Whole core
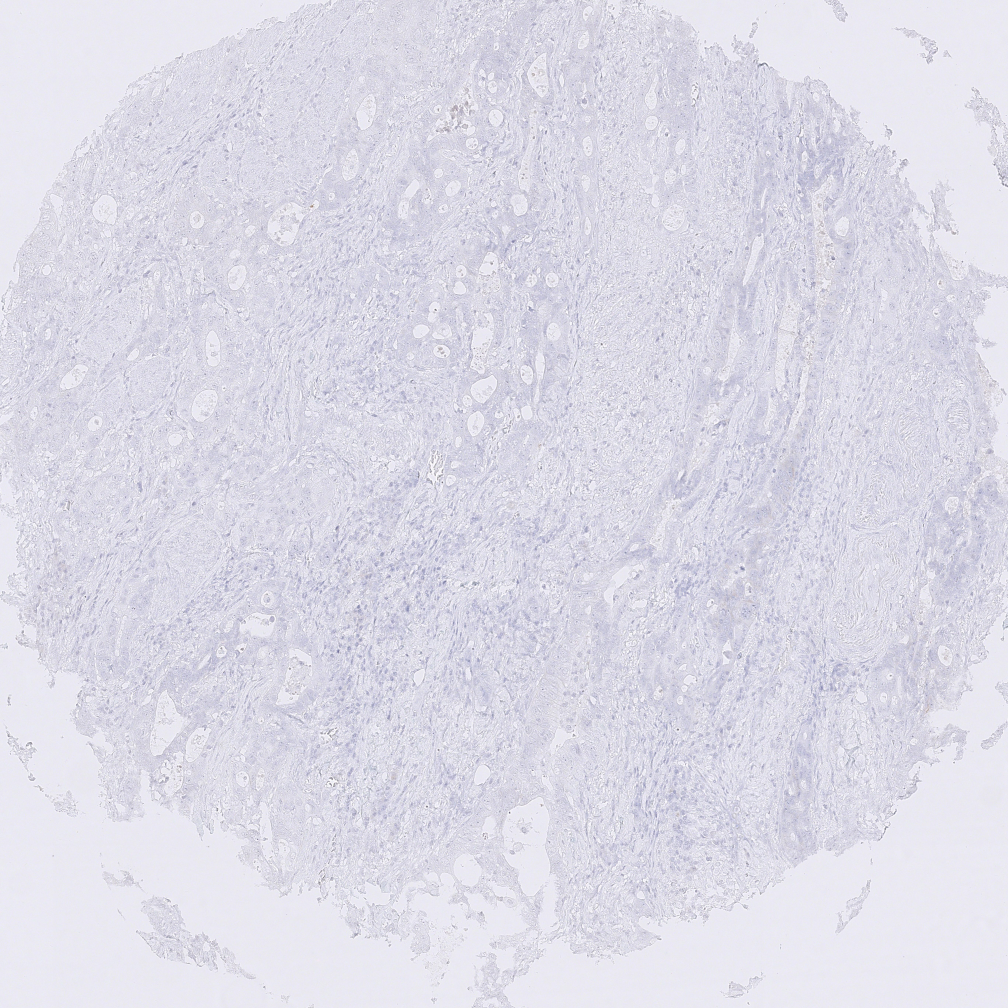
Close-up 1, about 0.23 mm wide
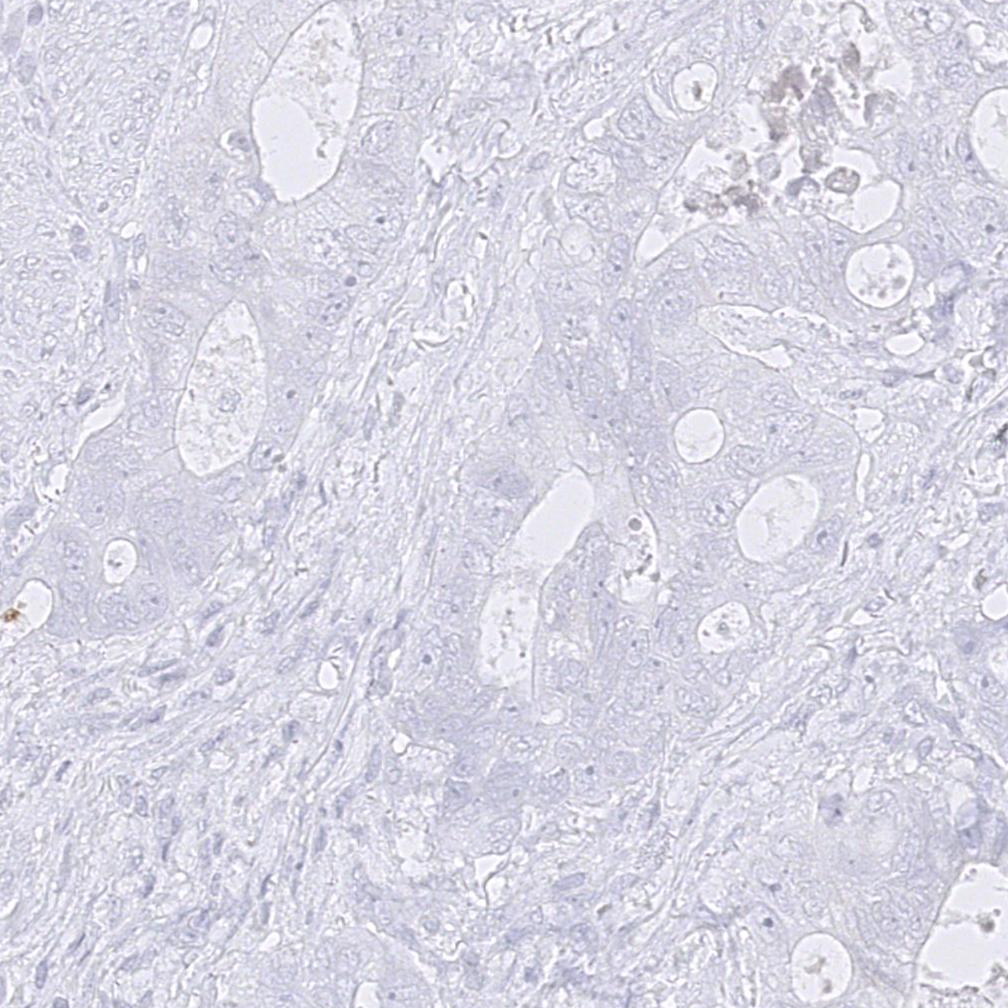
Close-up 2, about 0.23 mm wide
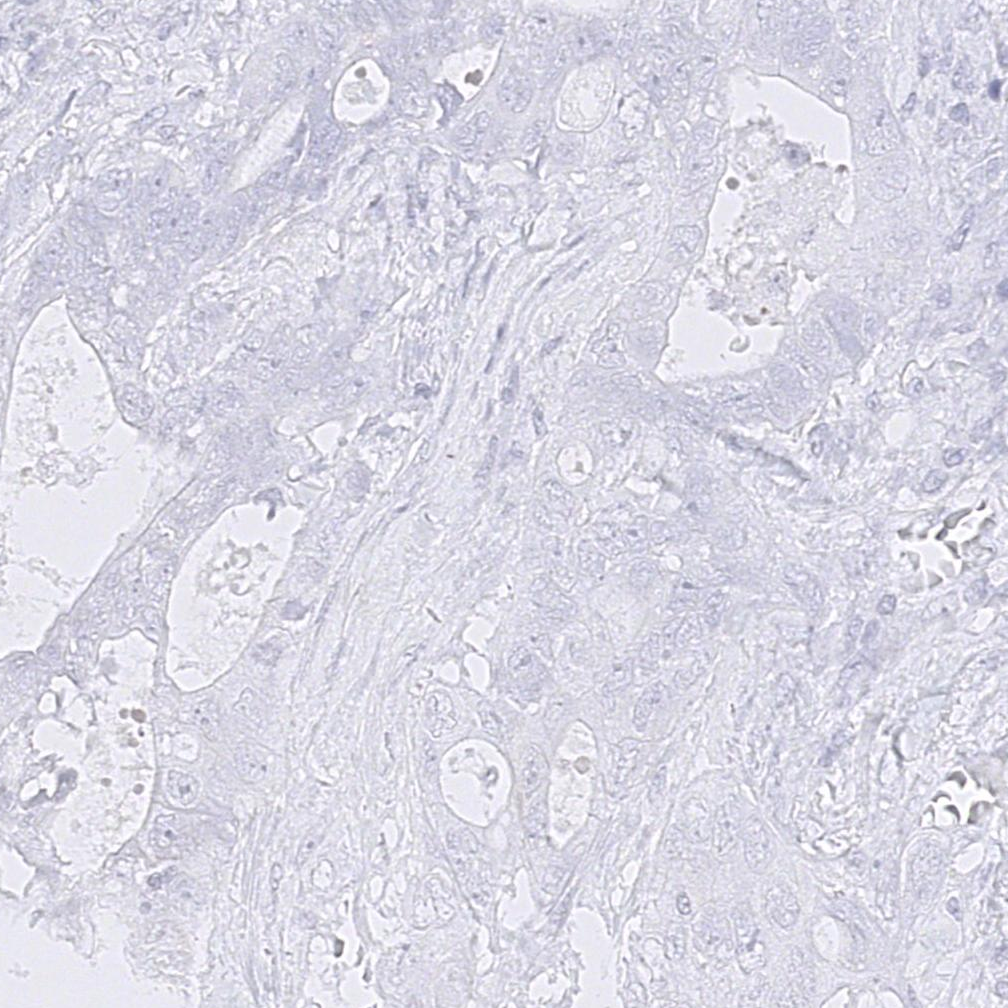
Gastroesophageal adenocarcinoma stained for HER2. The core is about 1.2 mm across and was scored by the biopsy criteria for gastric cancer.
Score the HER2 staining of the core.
HER2 IHC score: 0 (negative).